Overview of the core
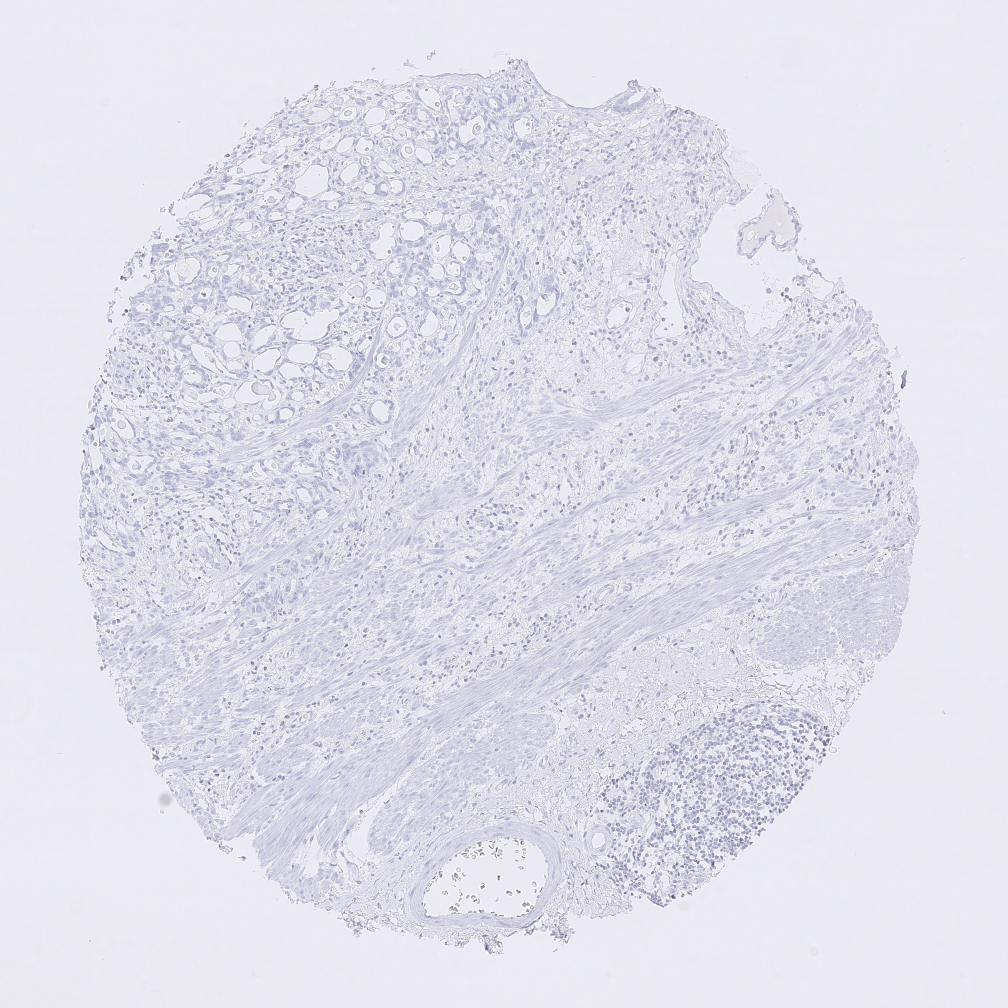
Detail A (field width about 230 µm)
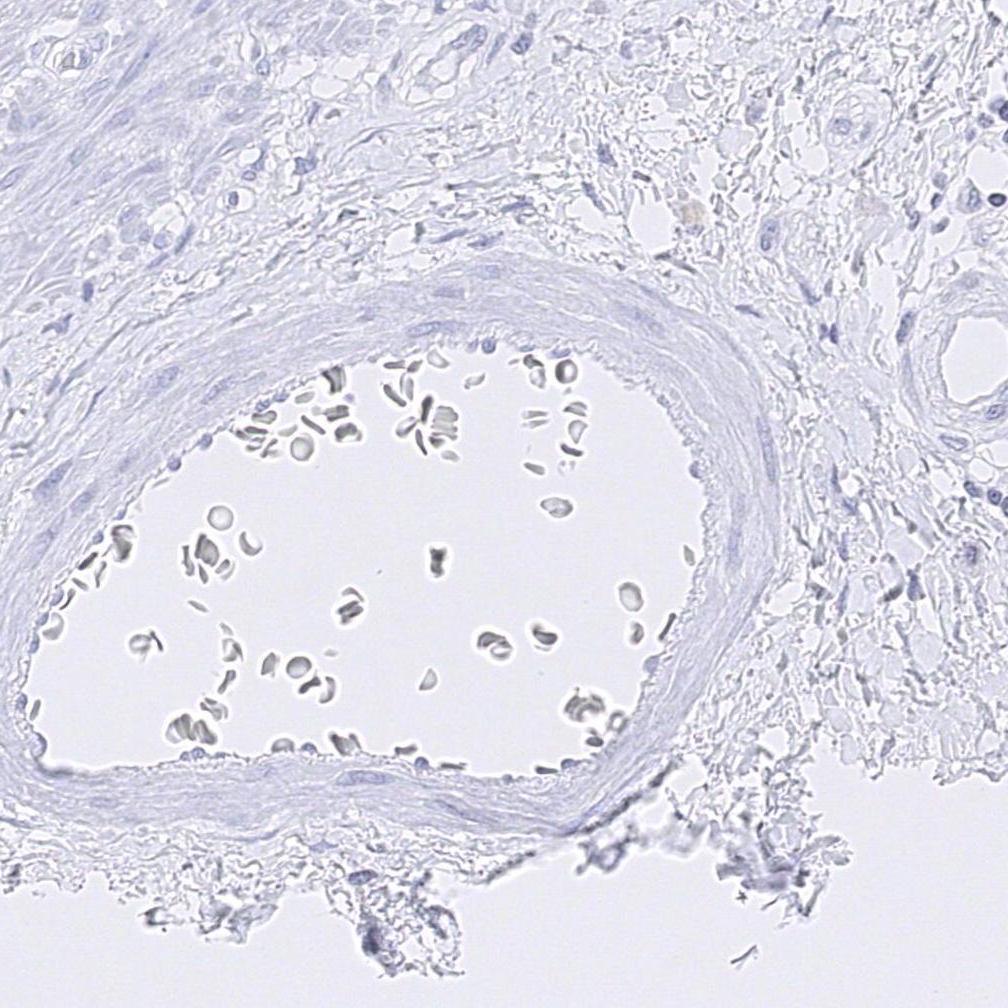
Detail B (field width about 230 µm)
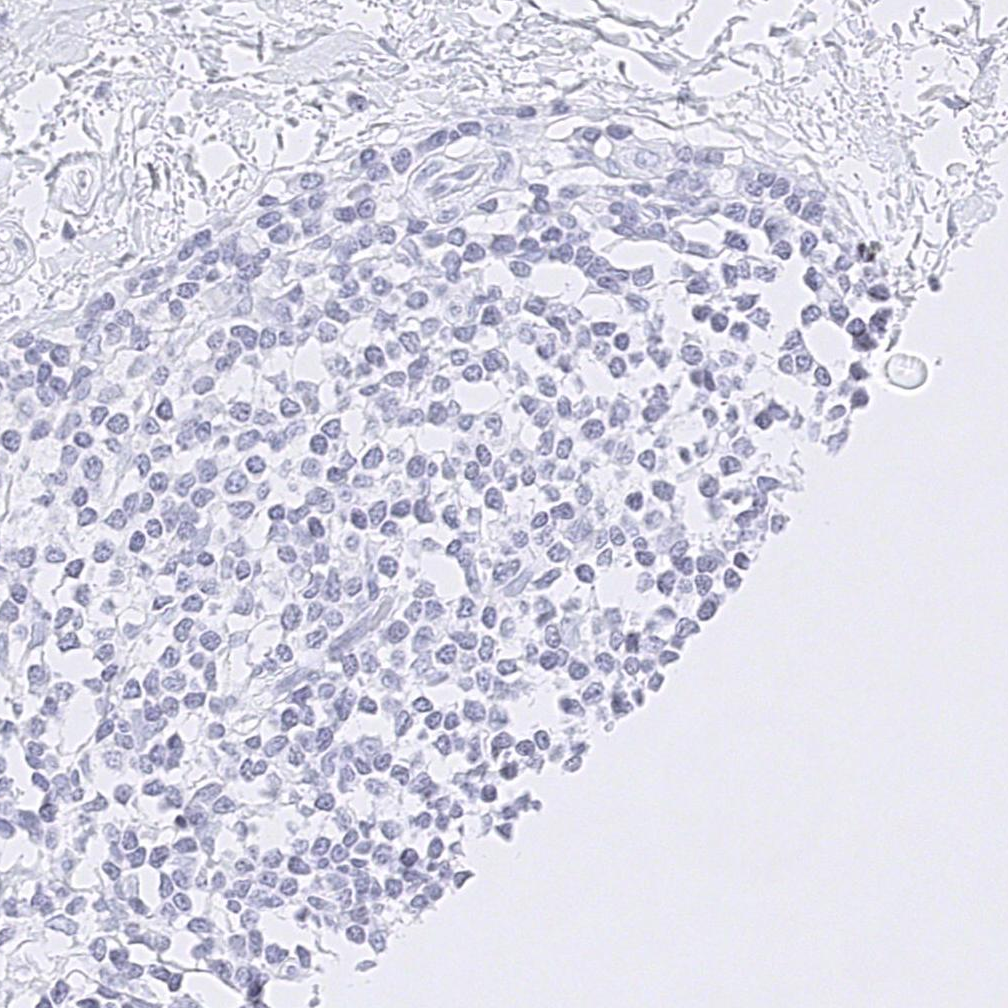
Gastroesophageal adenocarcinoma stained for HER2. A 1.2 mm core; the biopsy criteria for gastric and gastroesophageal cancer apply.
{"her2_ihc_score": "0", "interpretation": "negative"}